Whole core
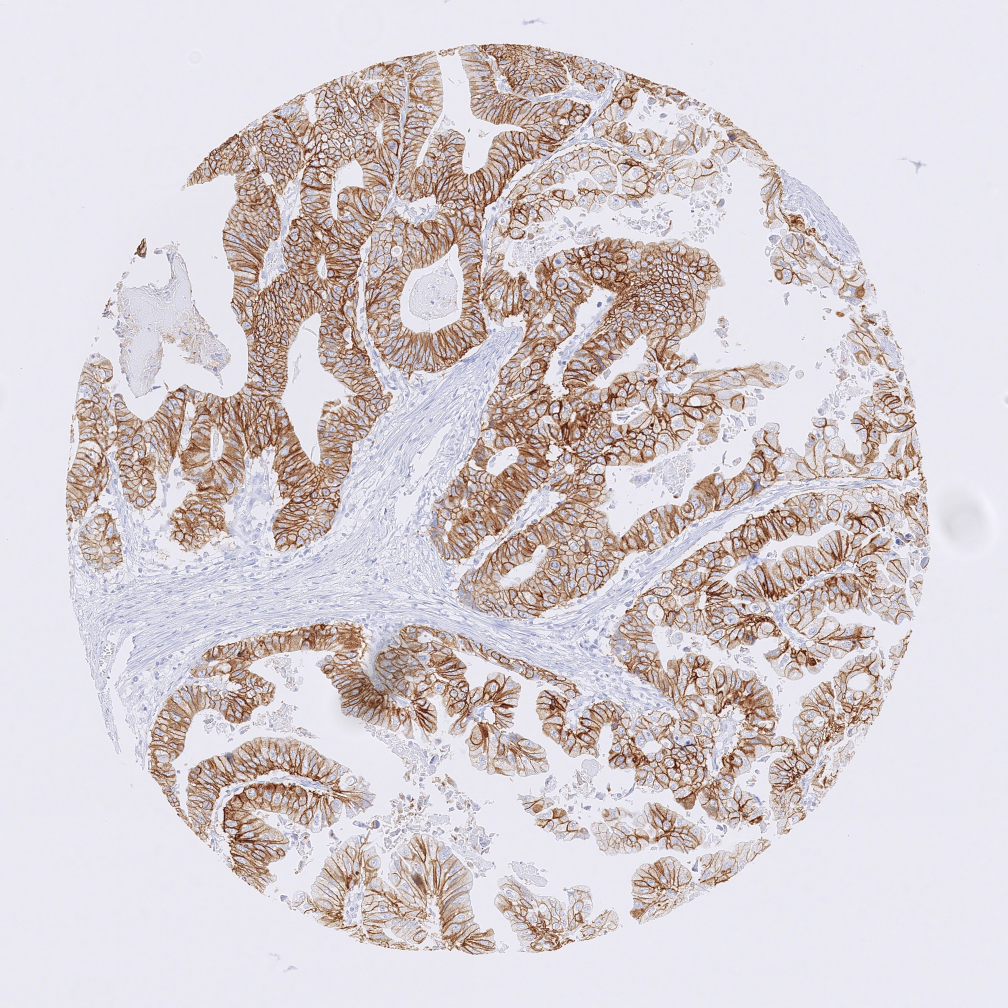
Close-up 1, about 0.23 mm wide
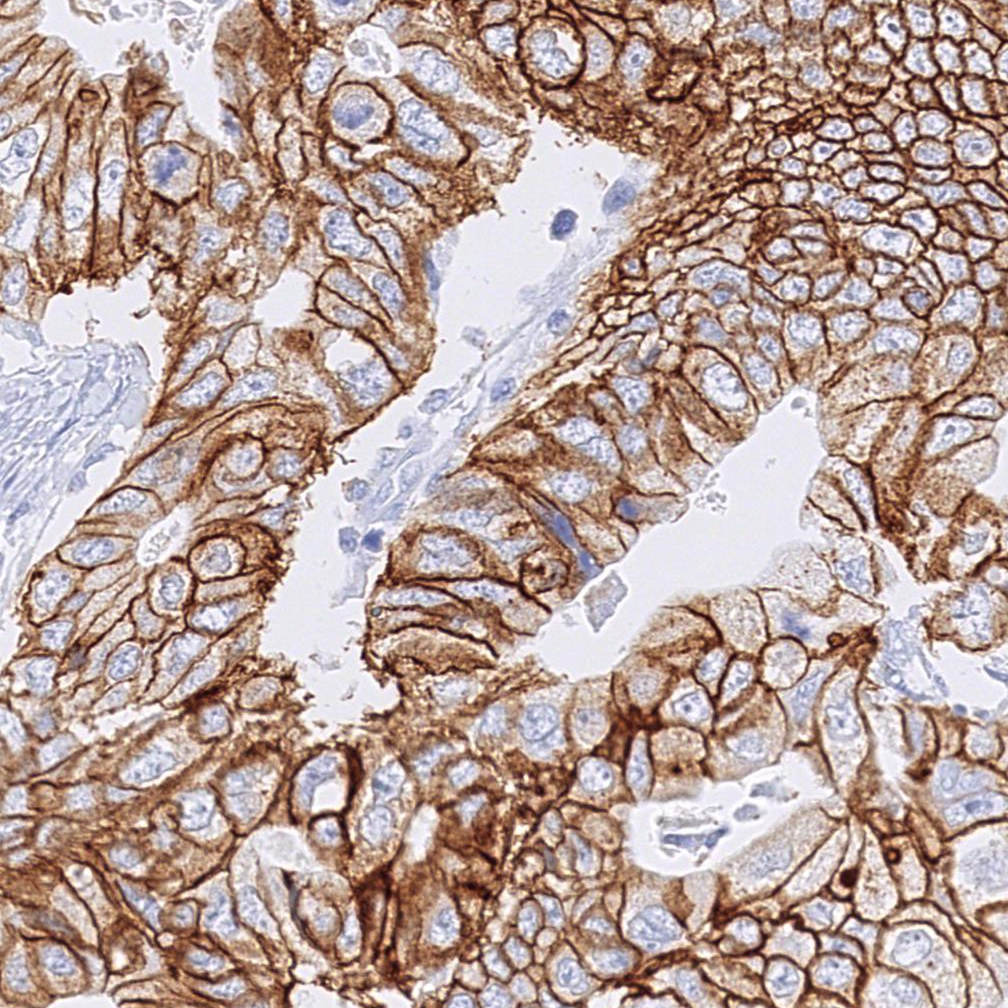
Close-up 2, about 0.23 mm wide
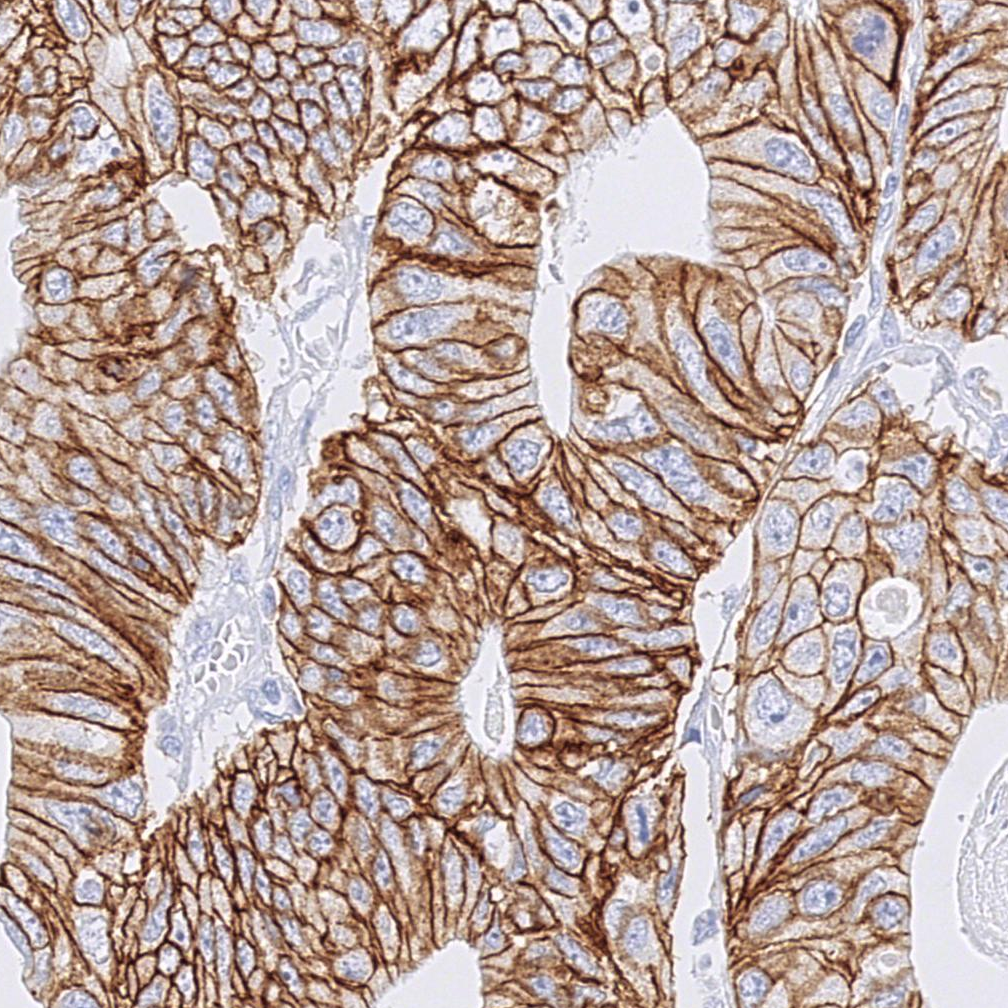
HER2 immunohistochemistry of a gastroesophageal adenocarcinoma, tissue microarray core.
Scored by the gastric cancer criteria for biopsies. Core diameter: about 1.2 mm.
IHC score: 3+, positive. This score means strong complete, basolateral or lateral membrane staining in a group of at least 5 tumor cells.